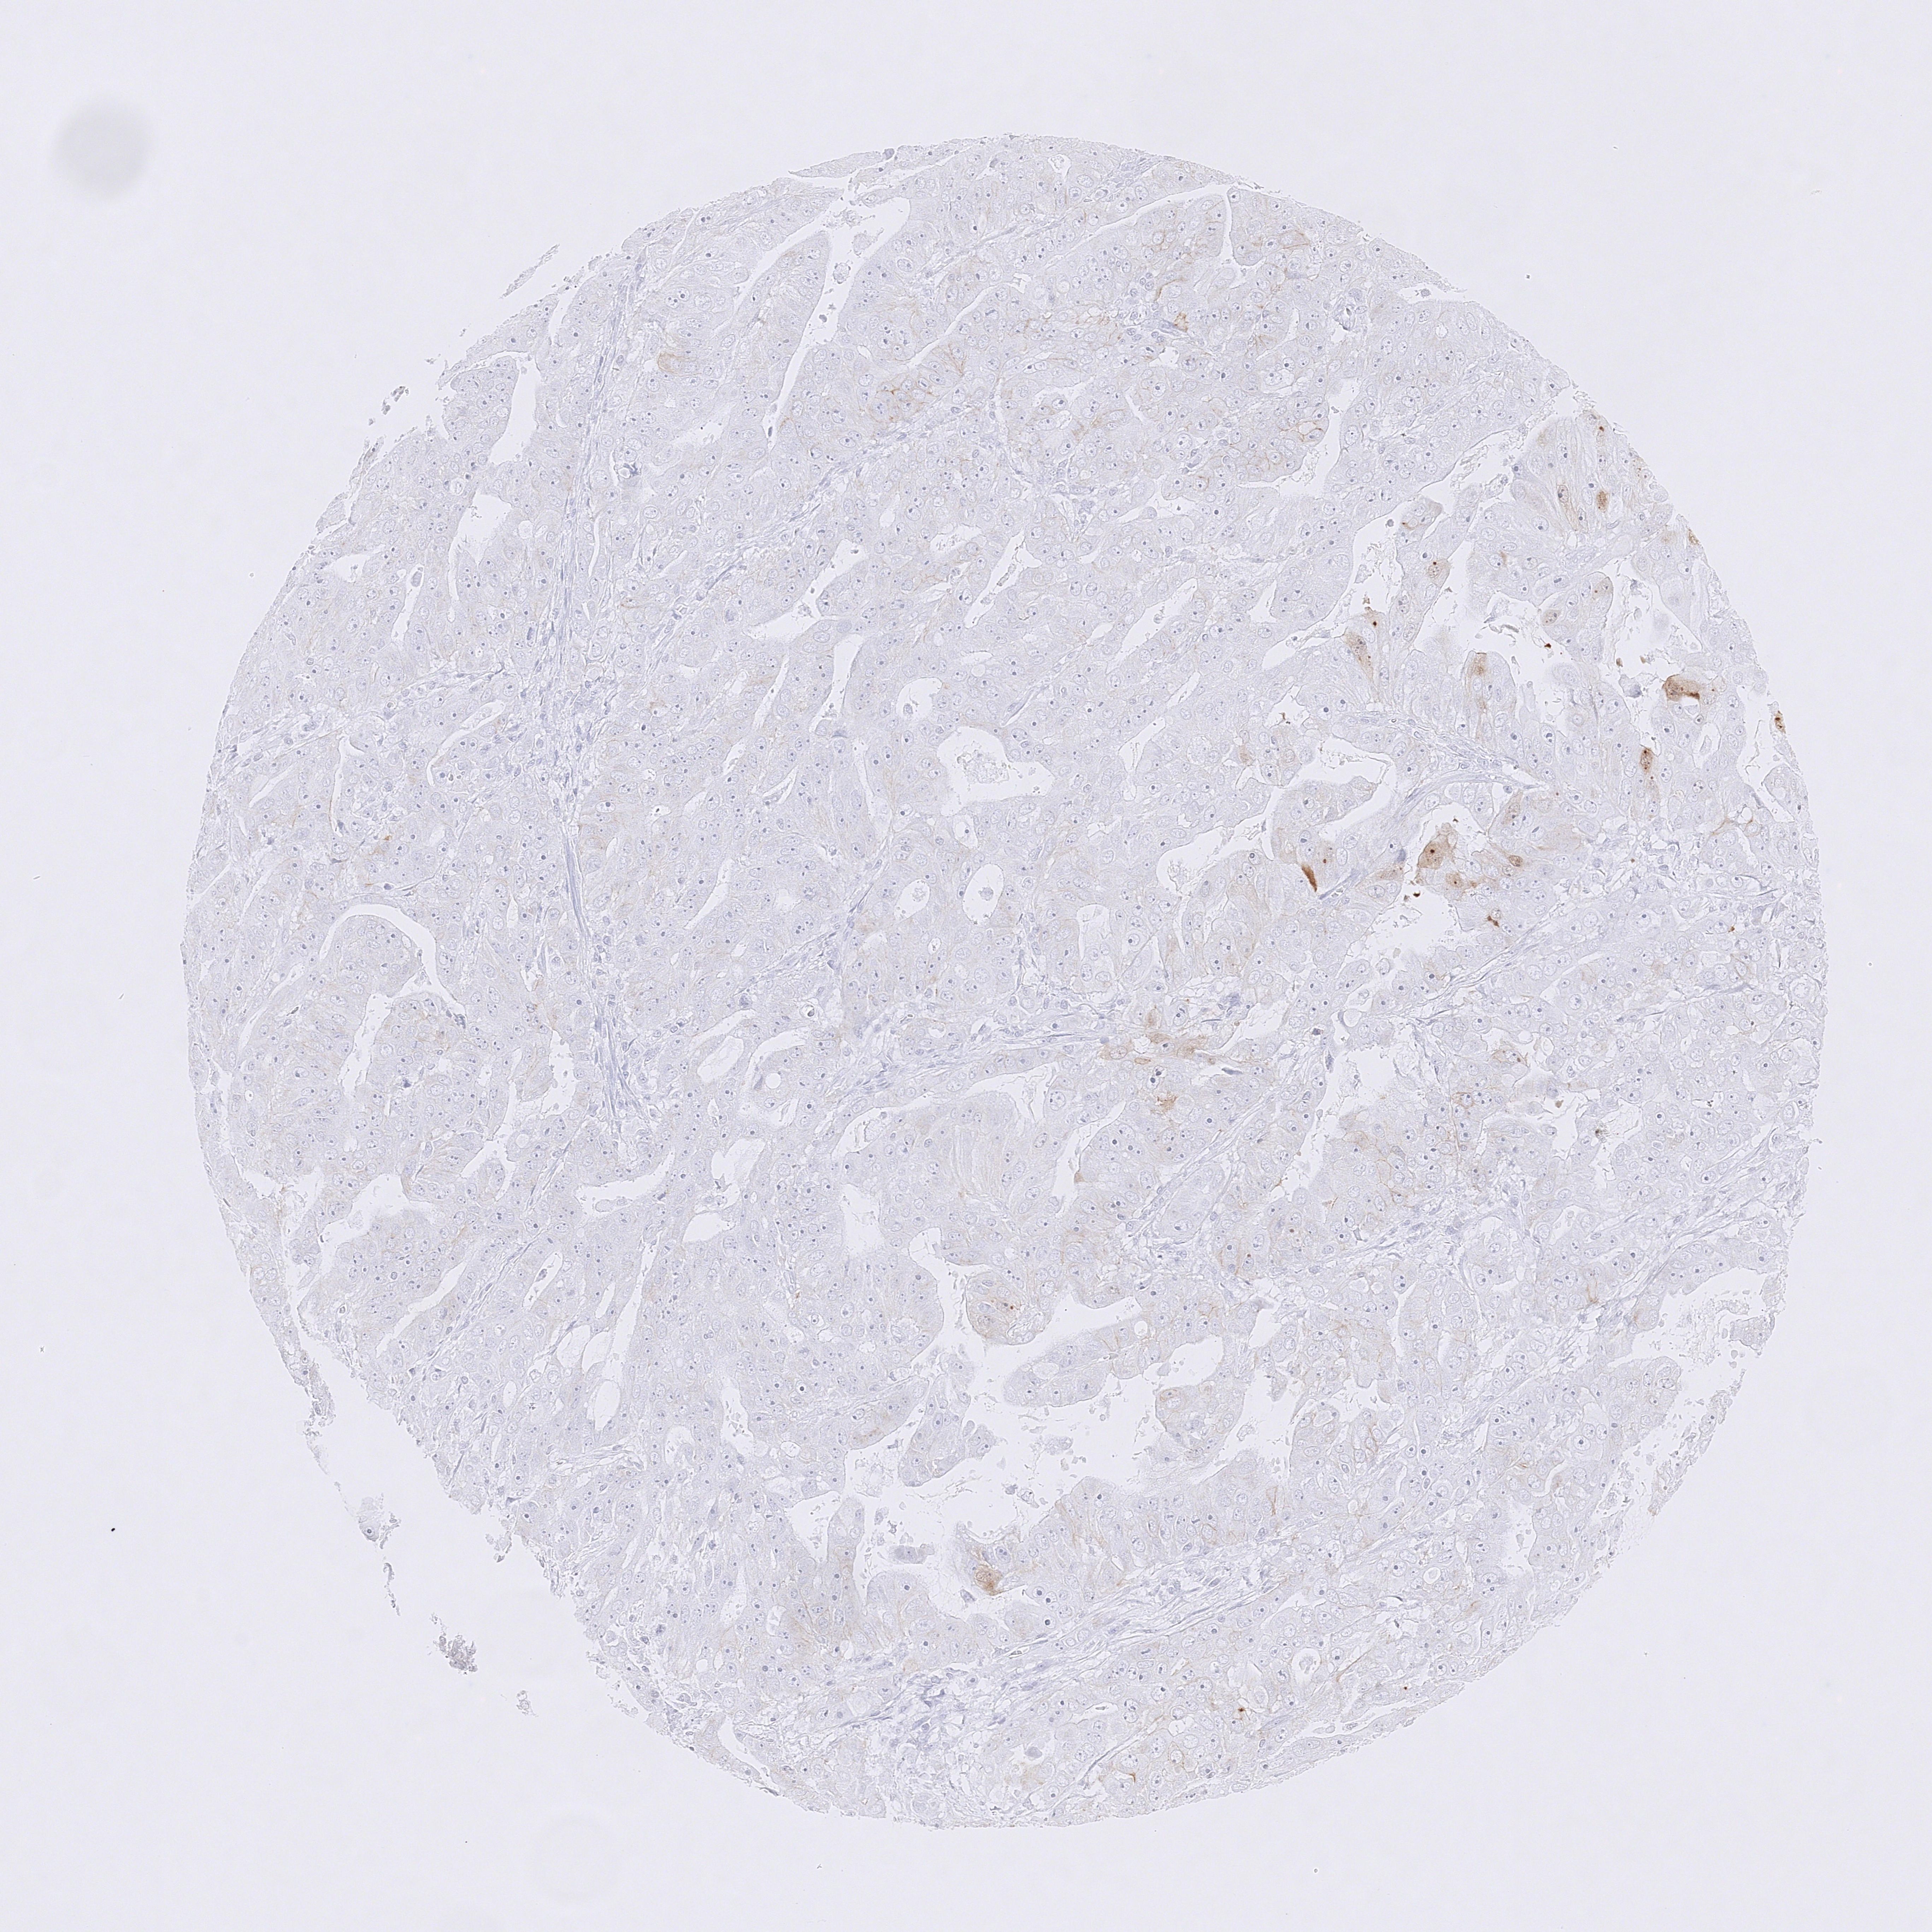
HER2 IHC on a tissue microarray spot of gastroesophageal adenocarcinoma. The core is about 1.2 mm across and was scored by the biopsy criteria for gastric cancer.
Score 0, which is negative.